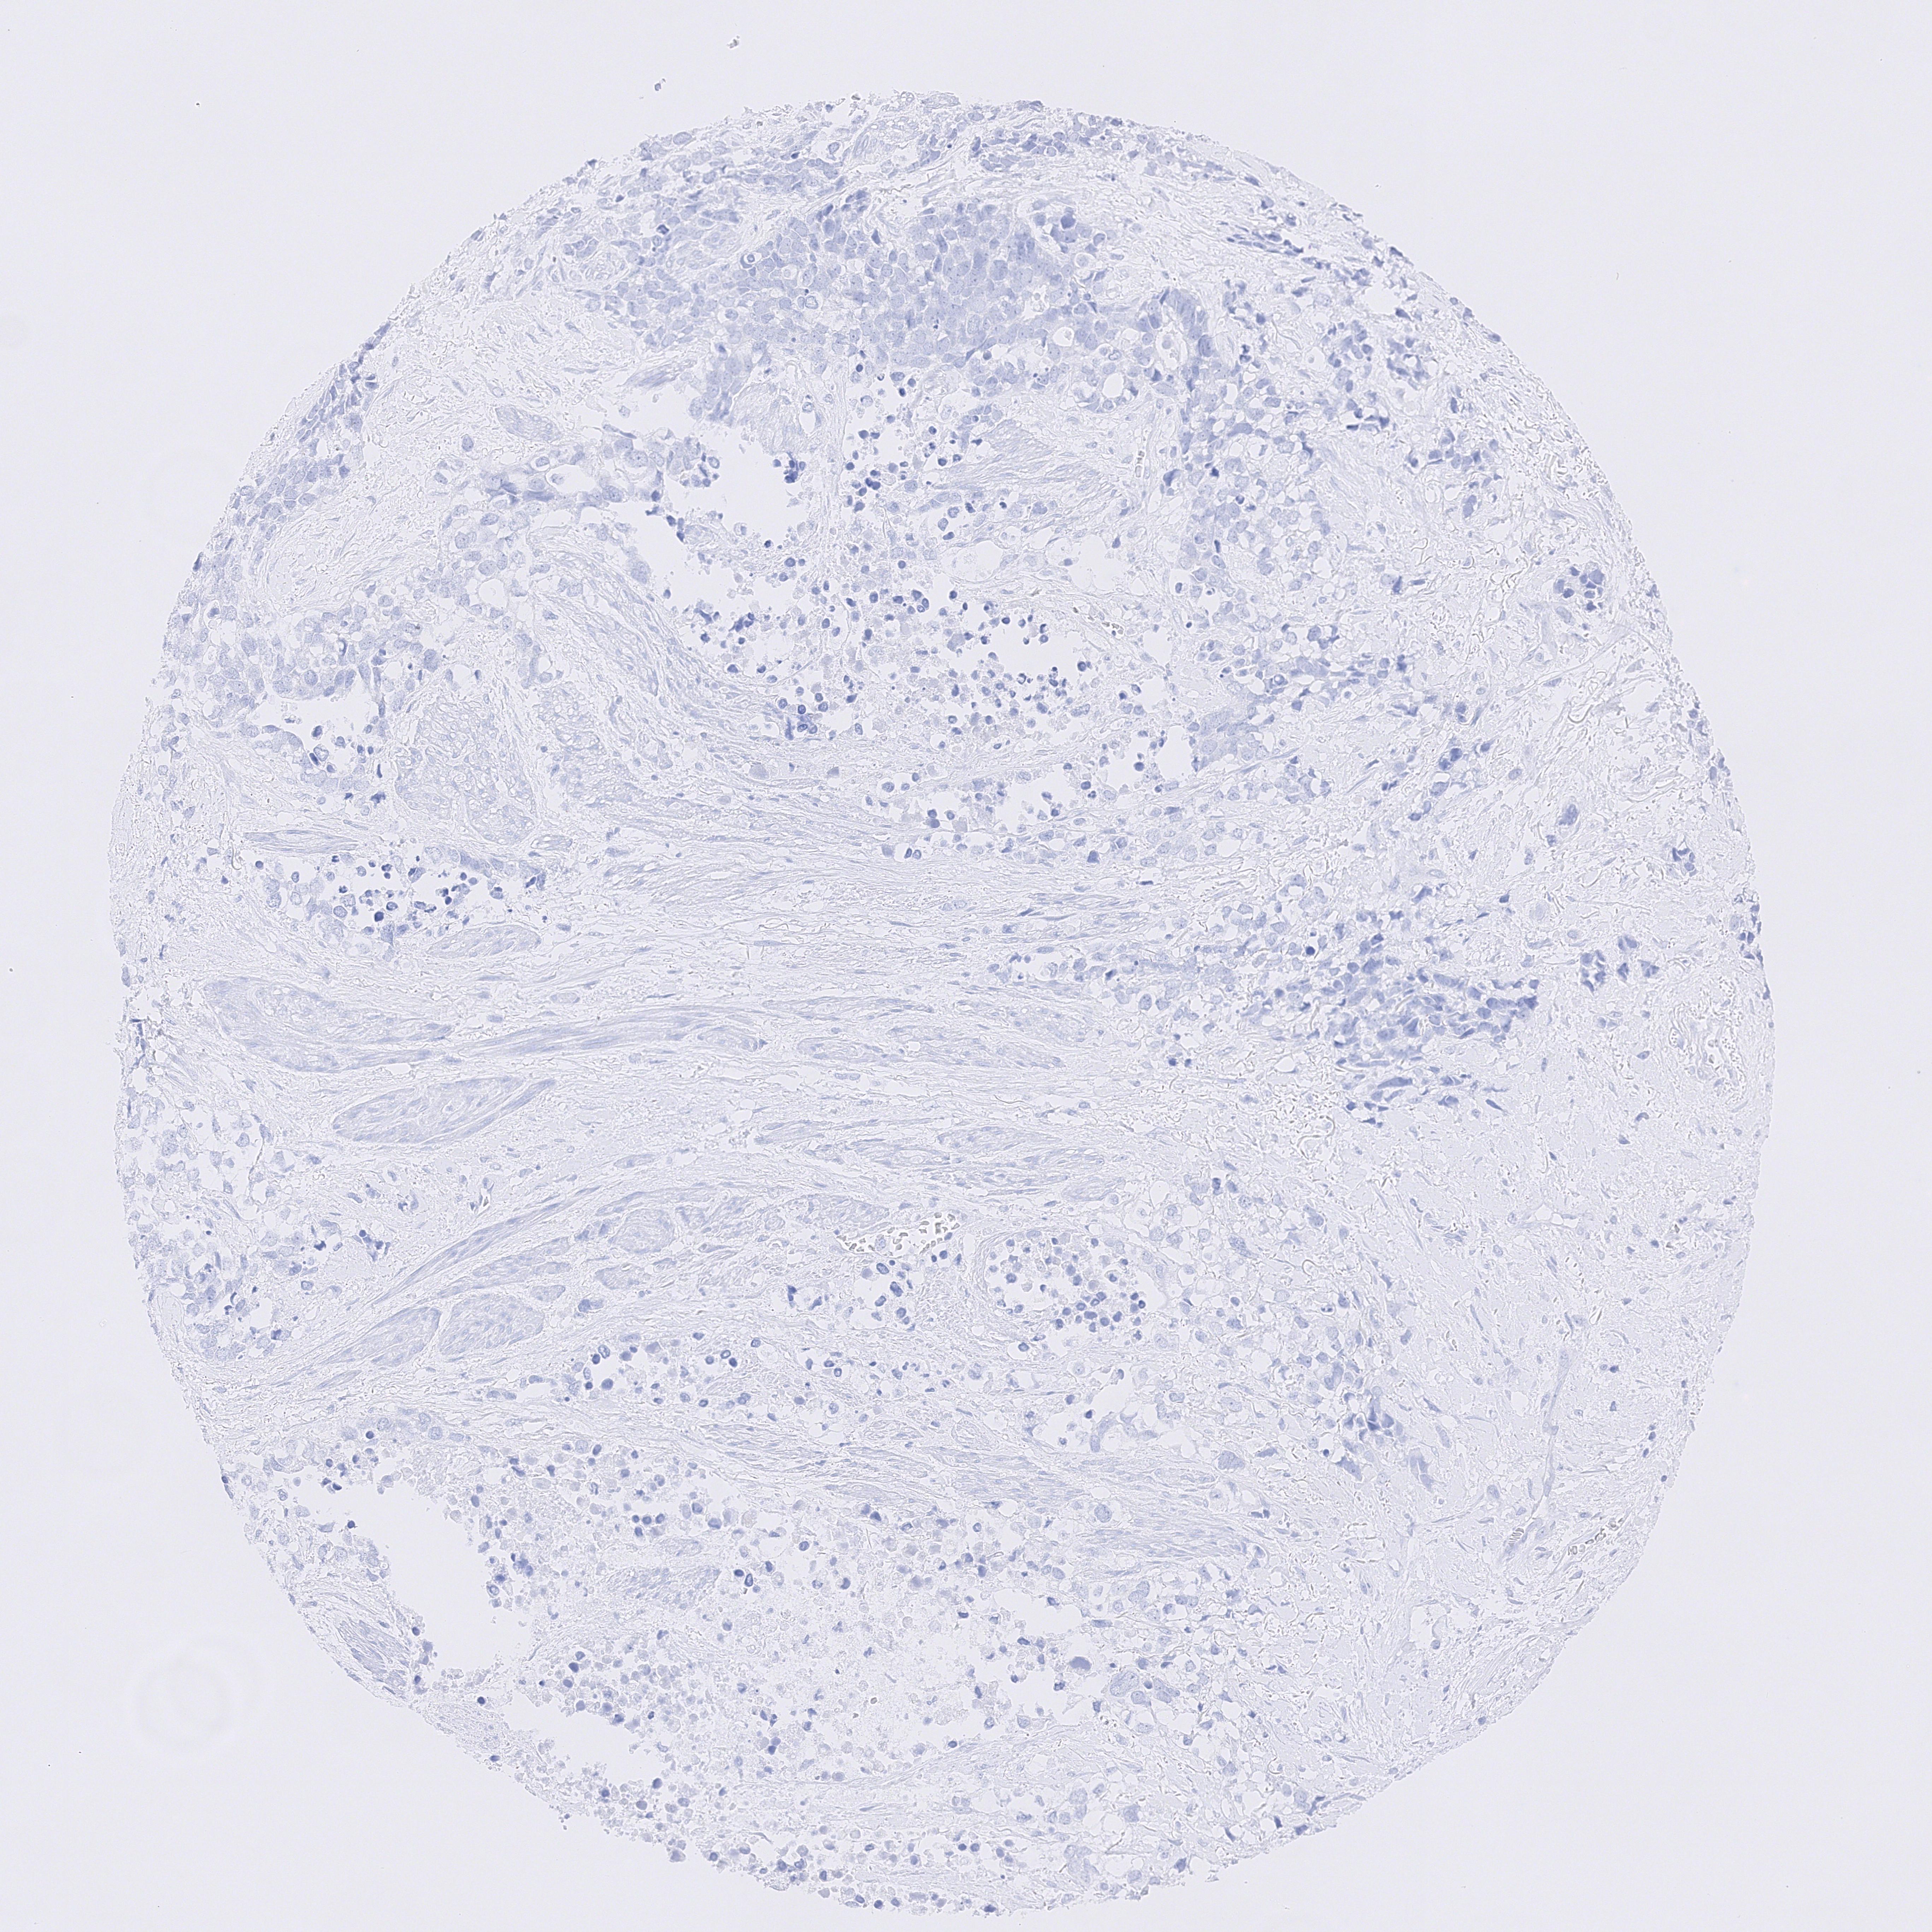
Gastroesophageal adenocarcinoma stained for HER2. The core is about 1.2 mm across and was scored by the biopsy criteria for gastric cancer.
{"her2_ihc_score": "0", "interpretation": "negative"}